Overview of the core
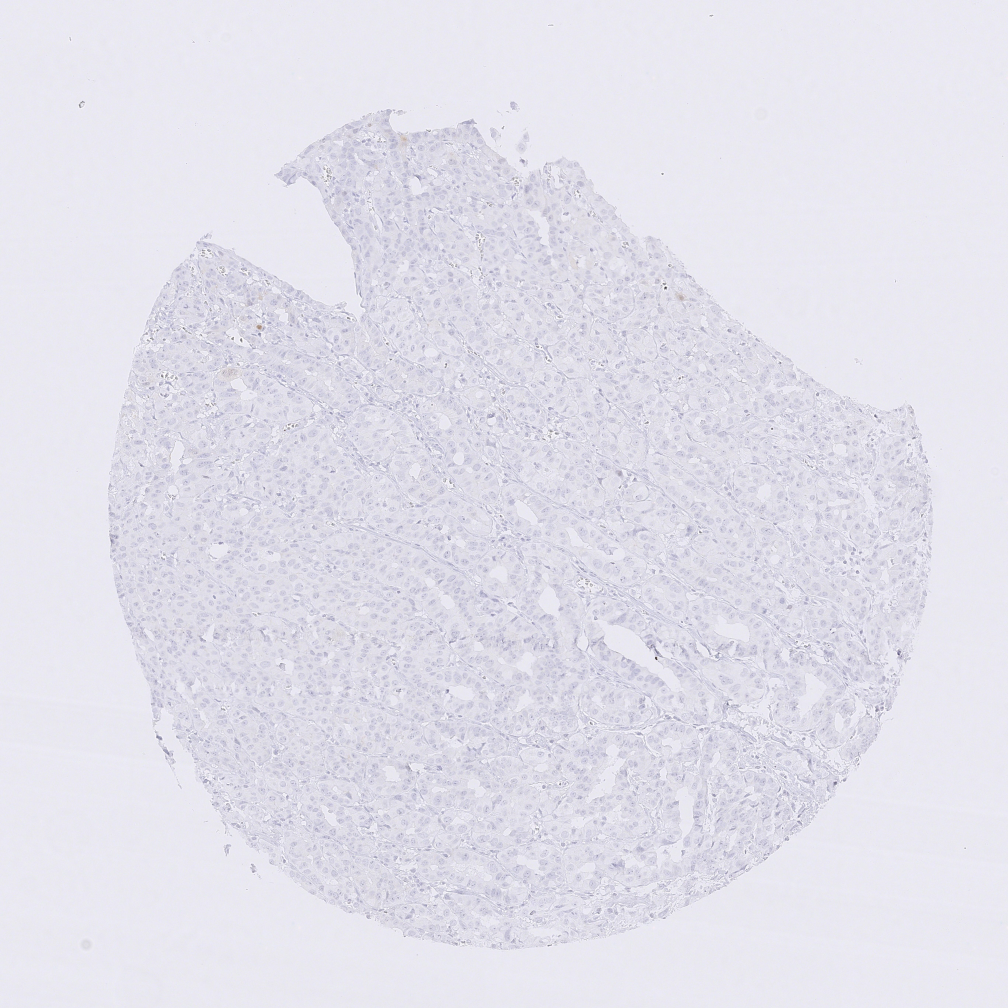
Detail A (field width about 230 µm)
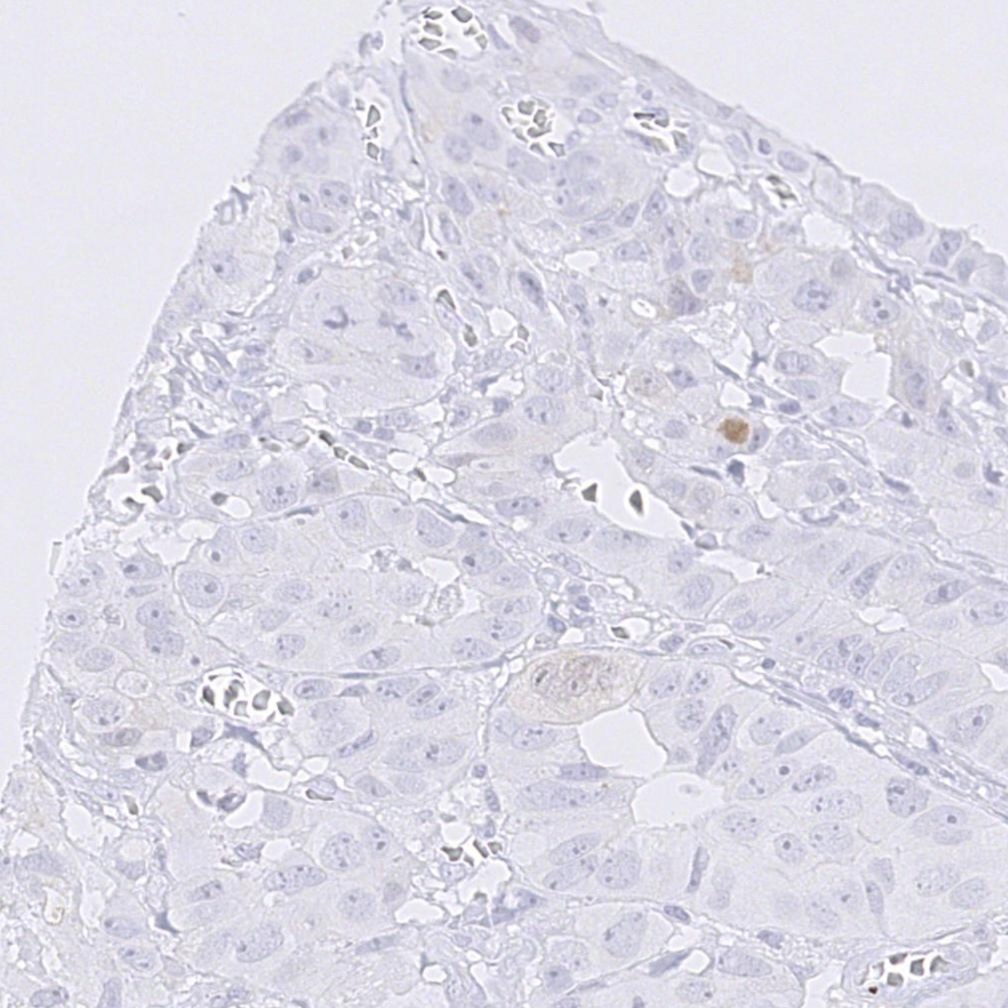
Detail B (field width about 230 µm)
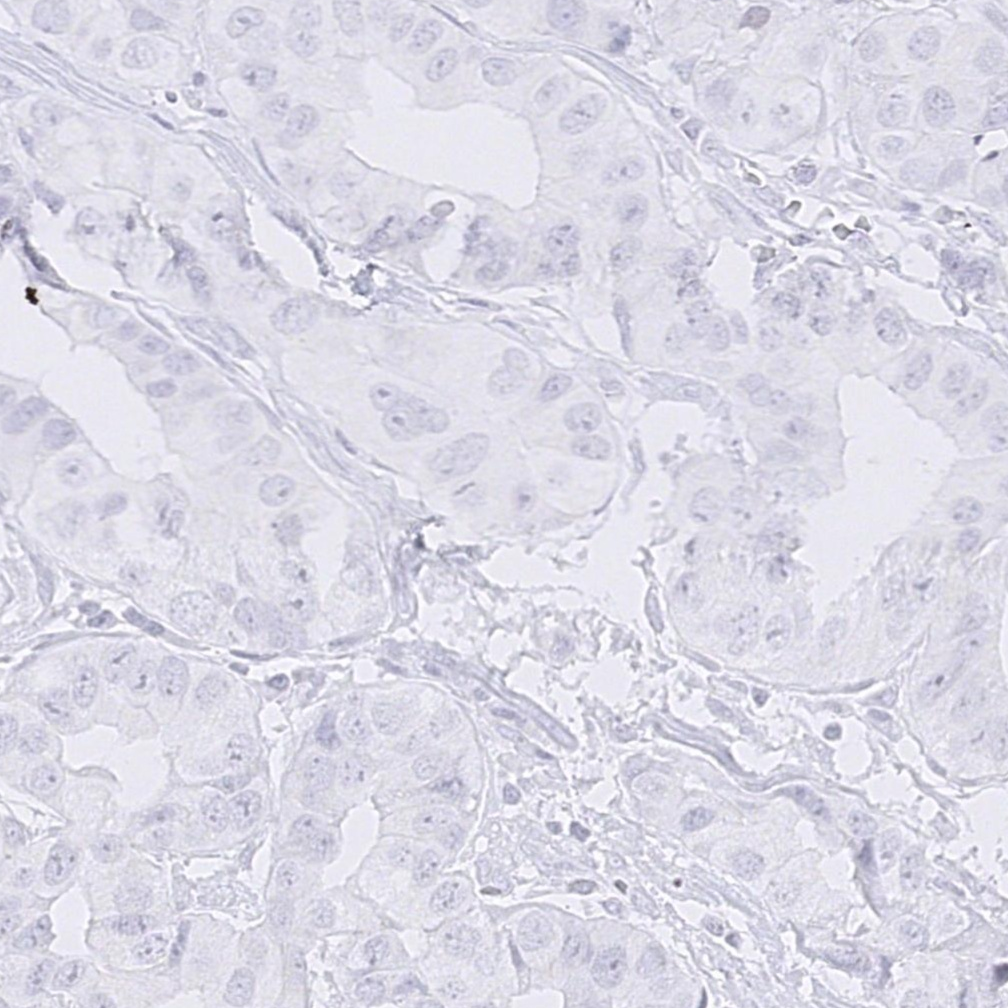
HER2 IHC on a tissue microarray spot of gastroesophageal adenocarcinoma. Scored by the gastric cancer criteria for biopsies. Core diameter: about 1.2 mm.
HER2 IHC score: 0
Interpretation: negative